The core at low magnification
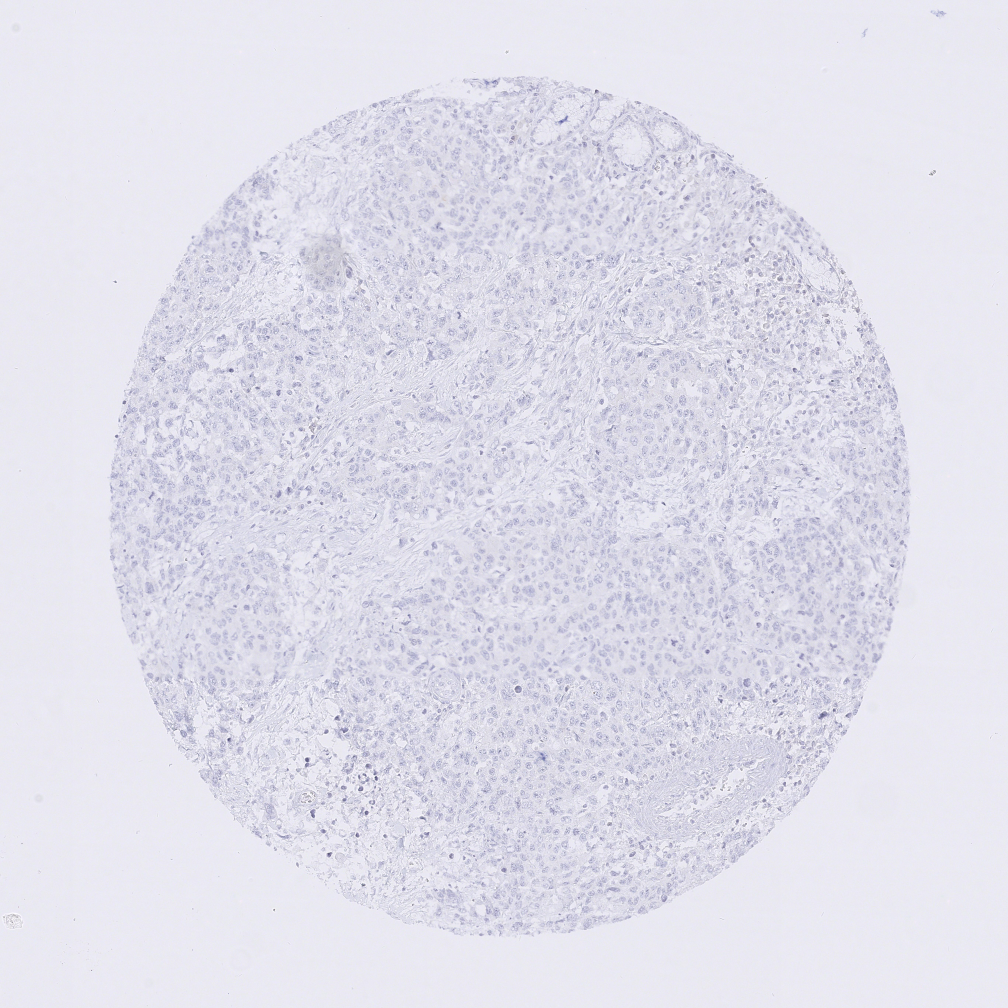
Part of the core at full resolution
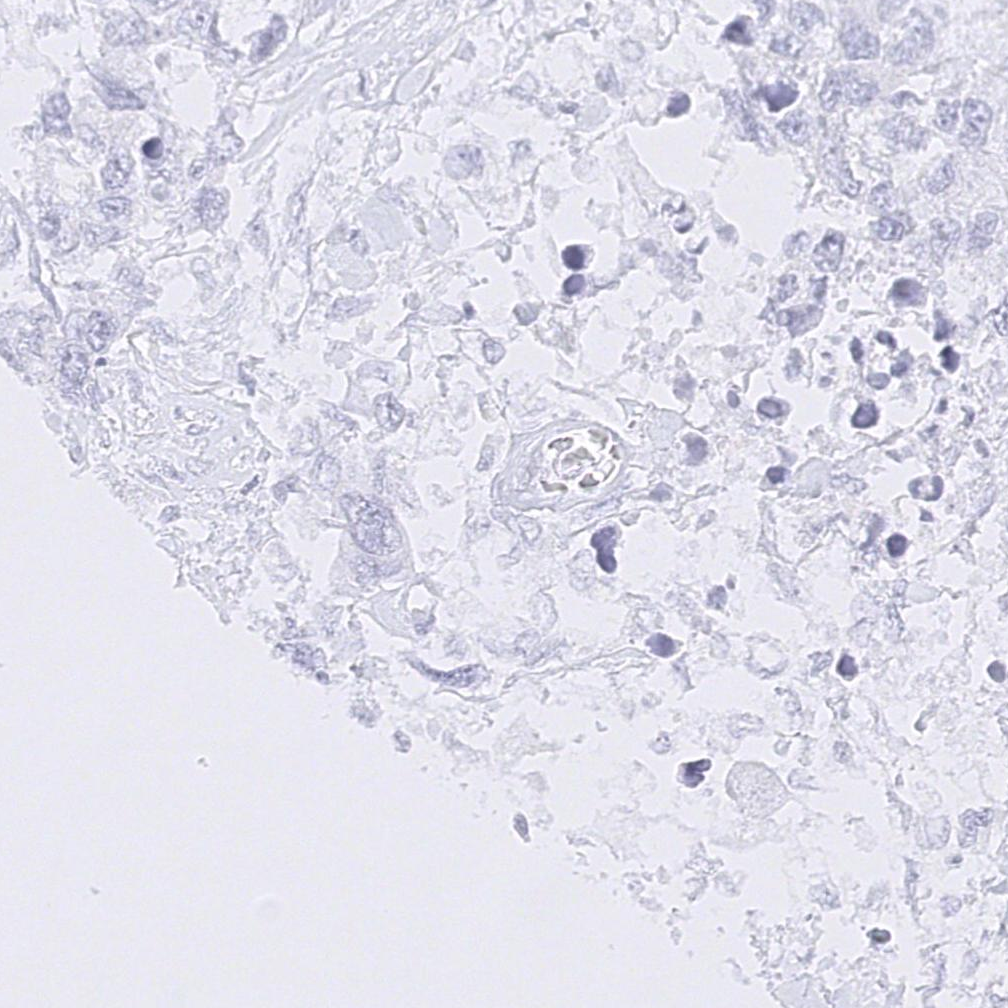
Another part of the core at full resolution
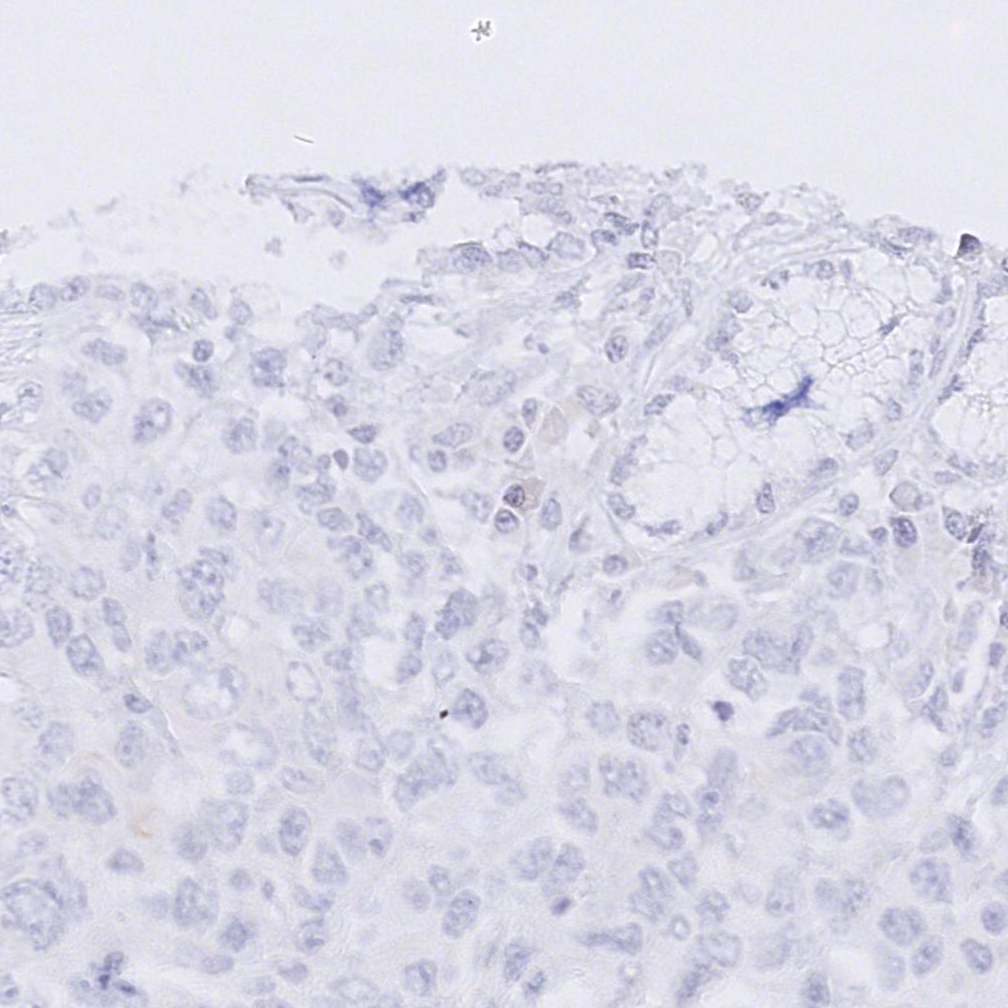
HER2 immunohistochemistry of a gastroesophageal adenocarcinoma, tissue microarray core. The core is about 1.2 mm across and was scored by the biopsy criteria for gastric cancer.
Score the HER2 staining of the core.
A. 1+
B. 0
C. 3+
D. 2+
B. 0